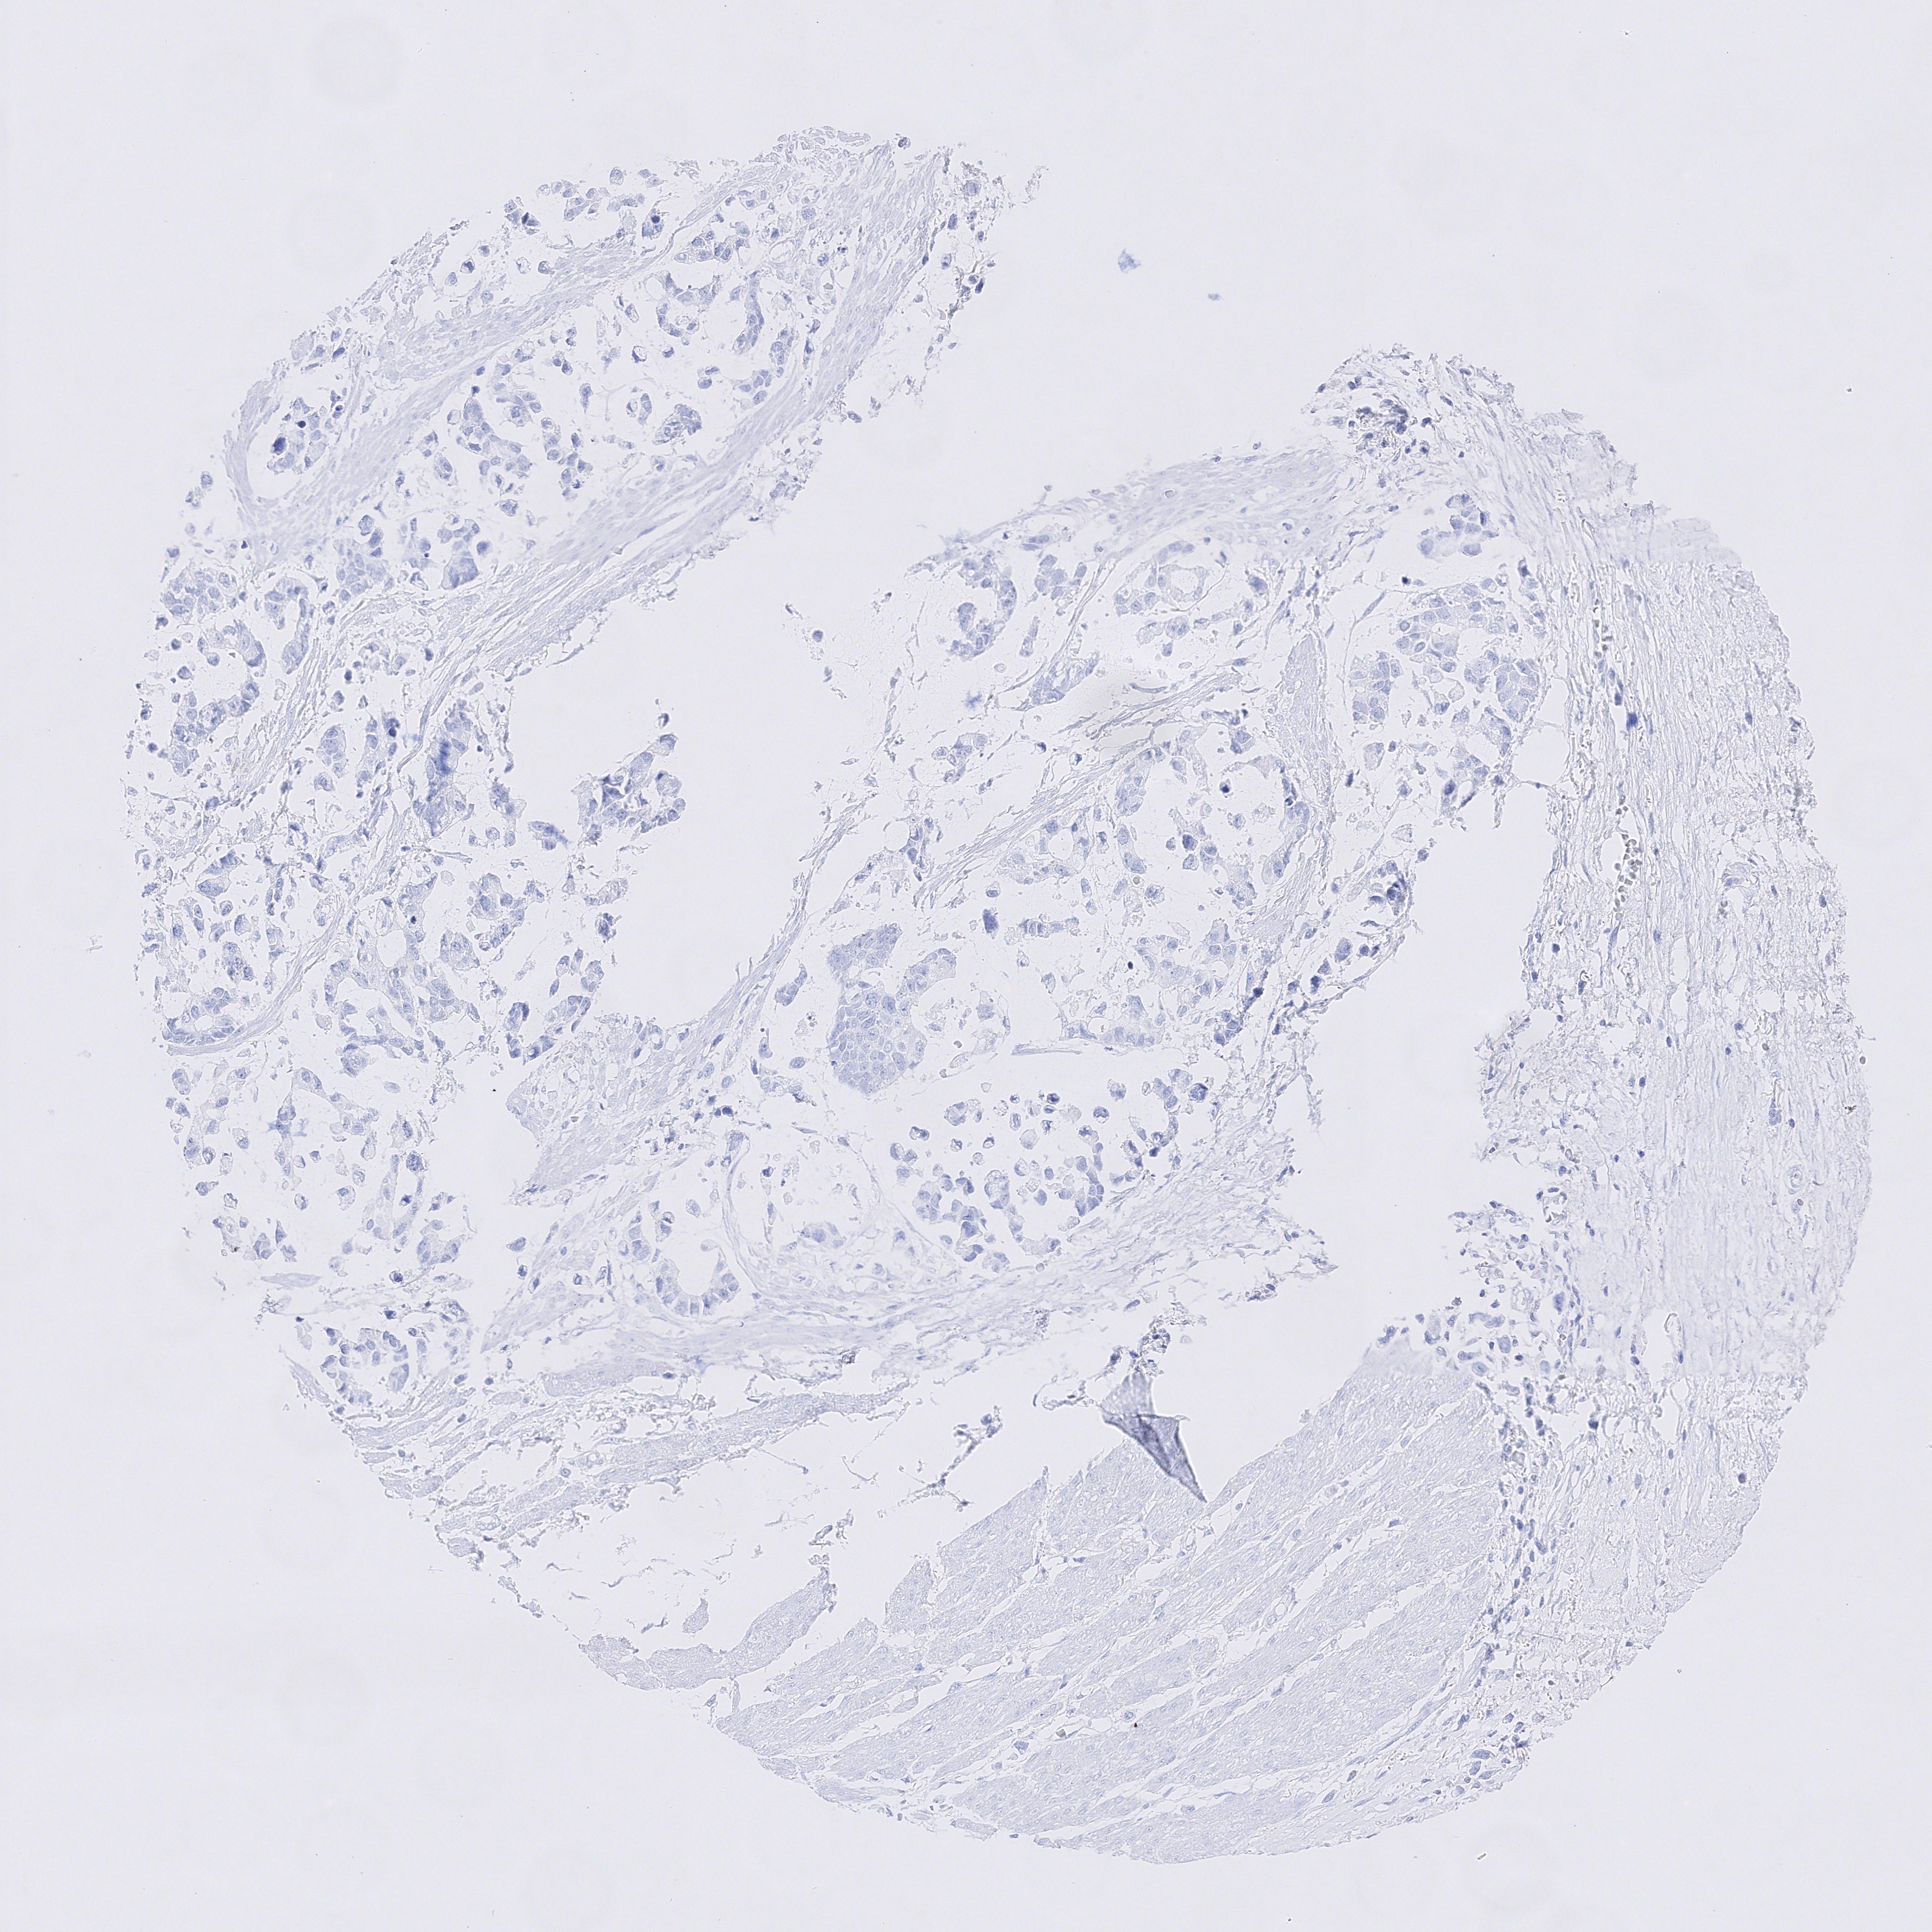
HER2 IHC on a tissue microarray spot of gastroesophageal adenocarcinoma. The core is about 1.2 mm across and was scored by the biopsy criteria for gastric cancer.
HER2 score 0, negative.